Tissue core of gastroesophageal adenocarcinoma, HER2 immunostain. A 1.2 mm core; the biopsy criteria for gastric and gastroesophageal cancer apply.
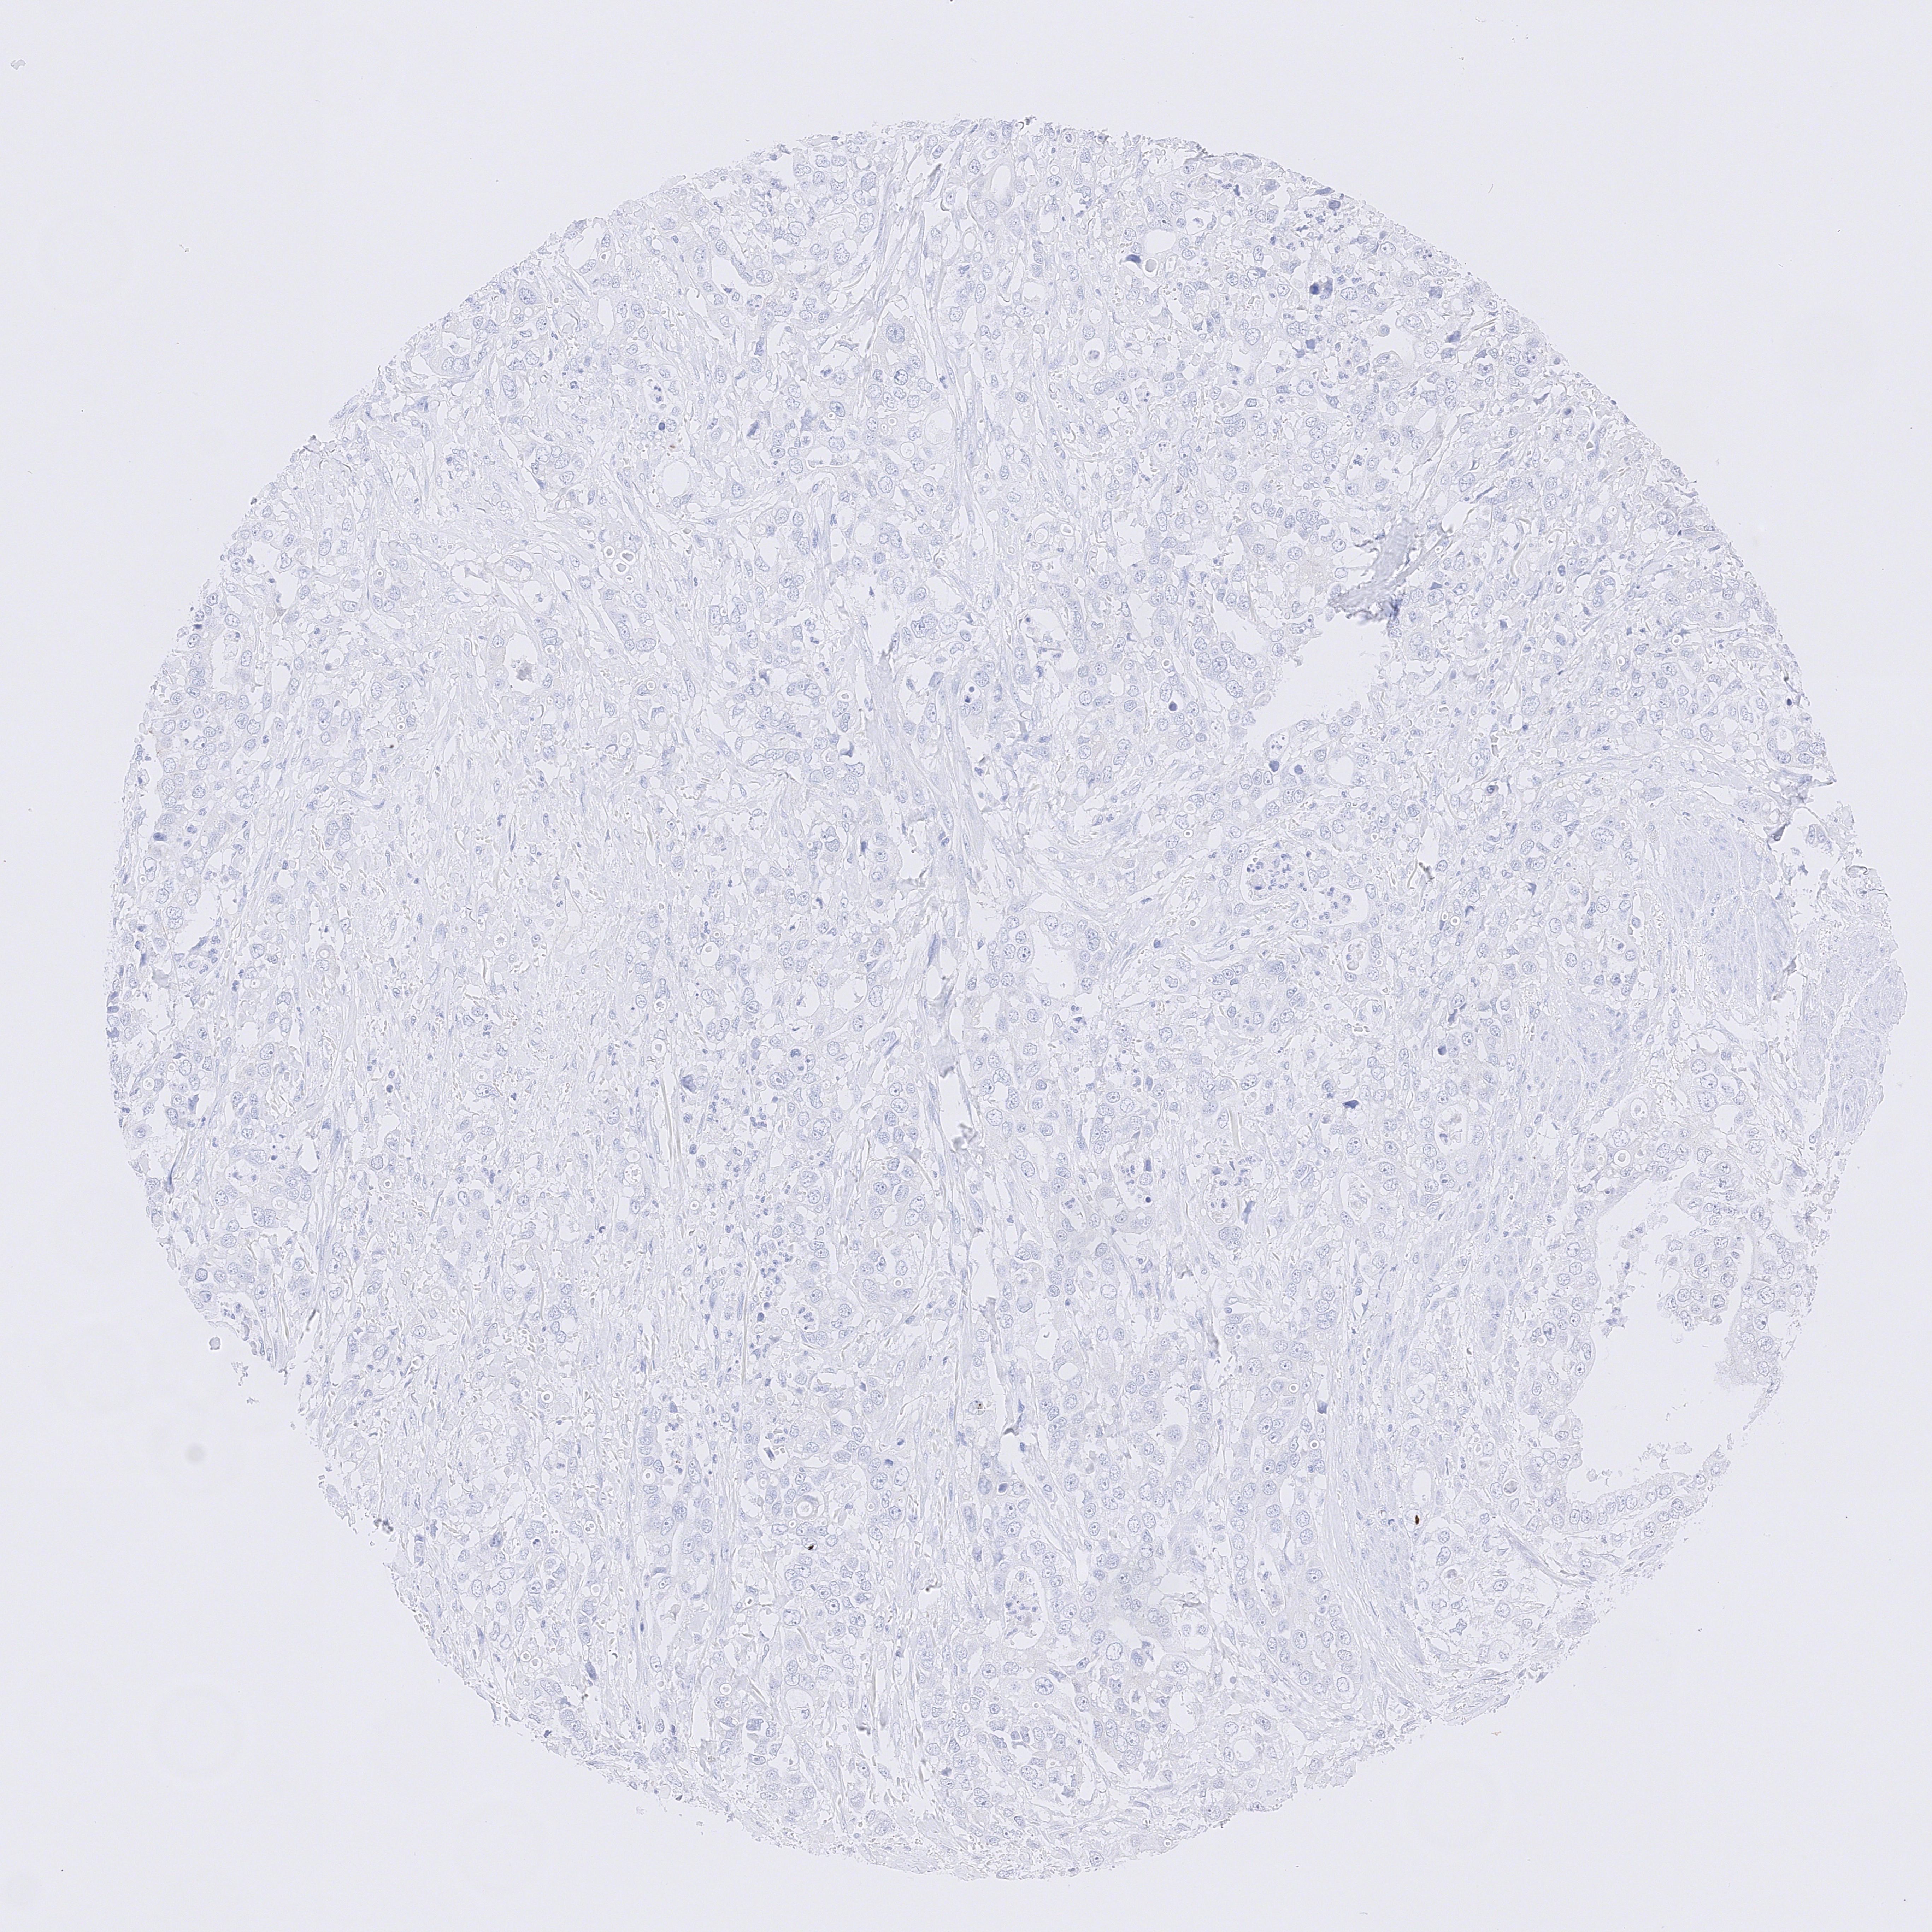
{"her2_status": "negative"}